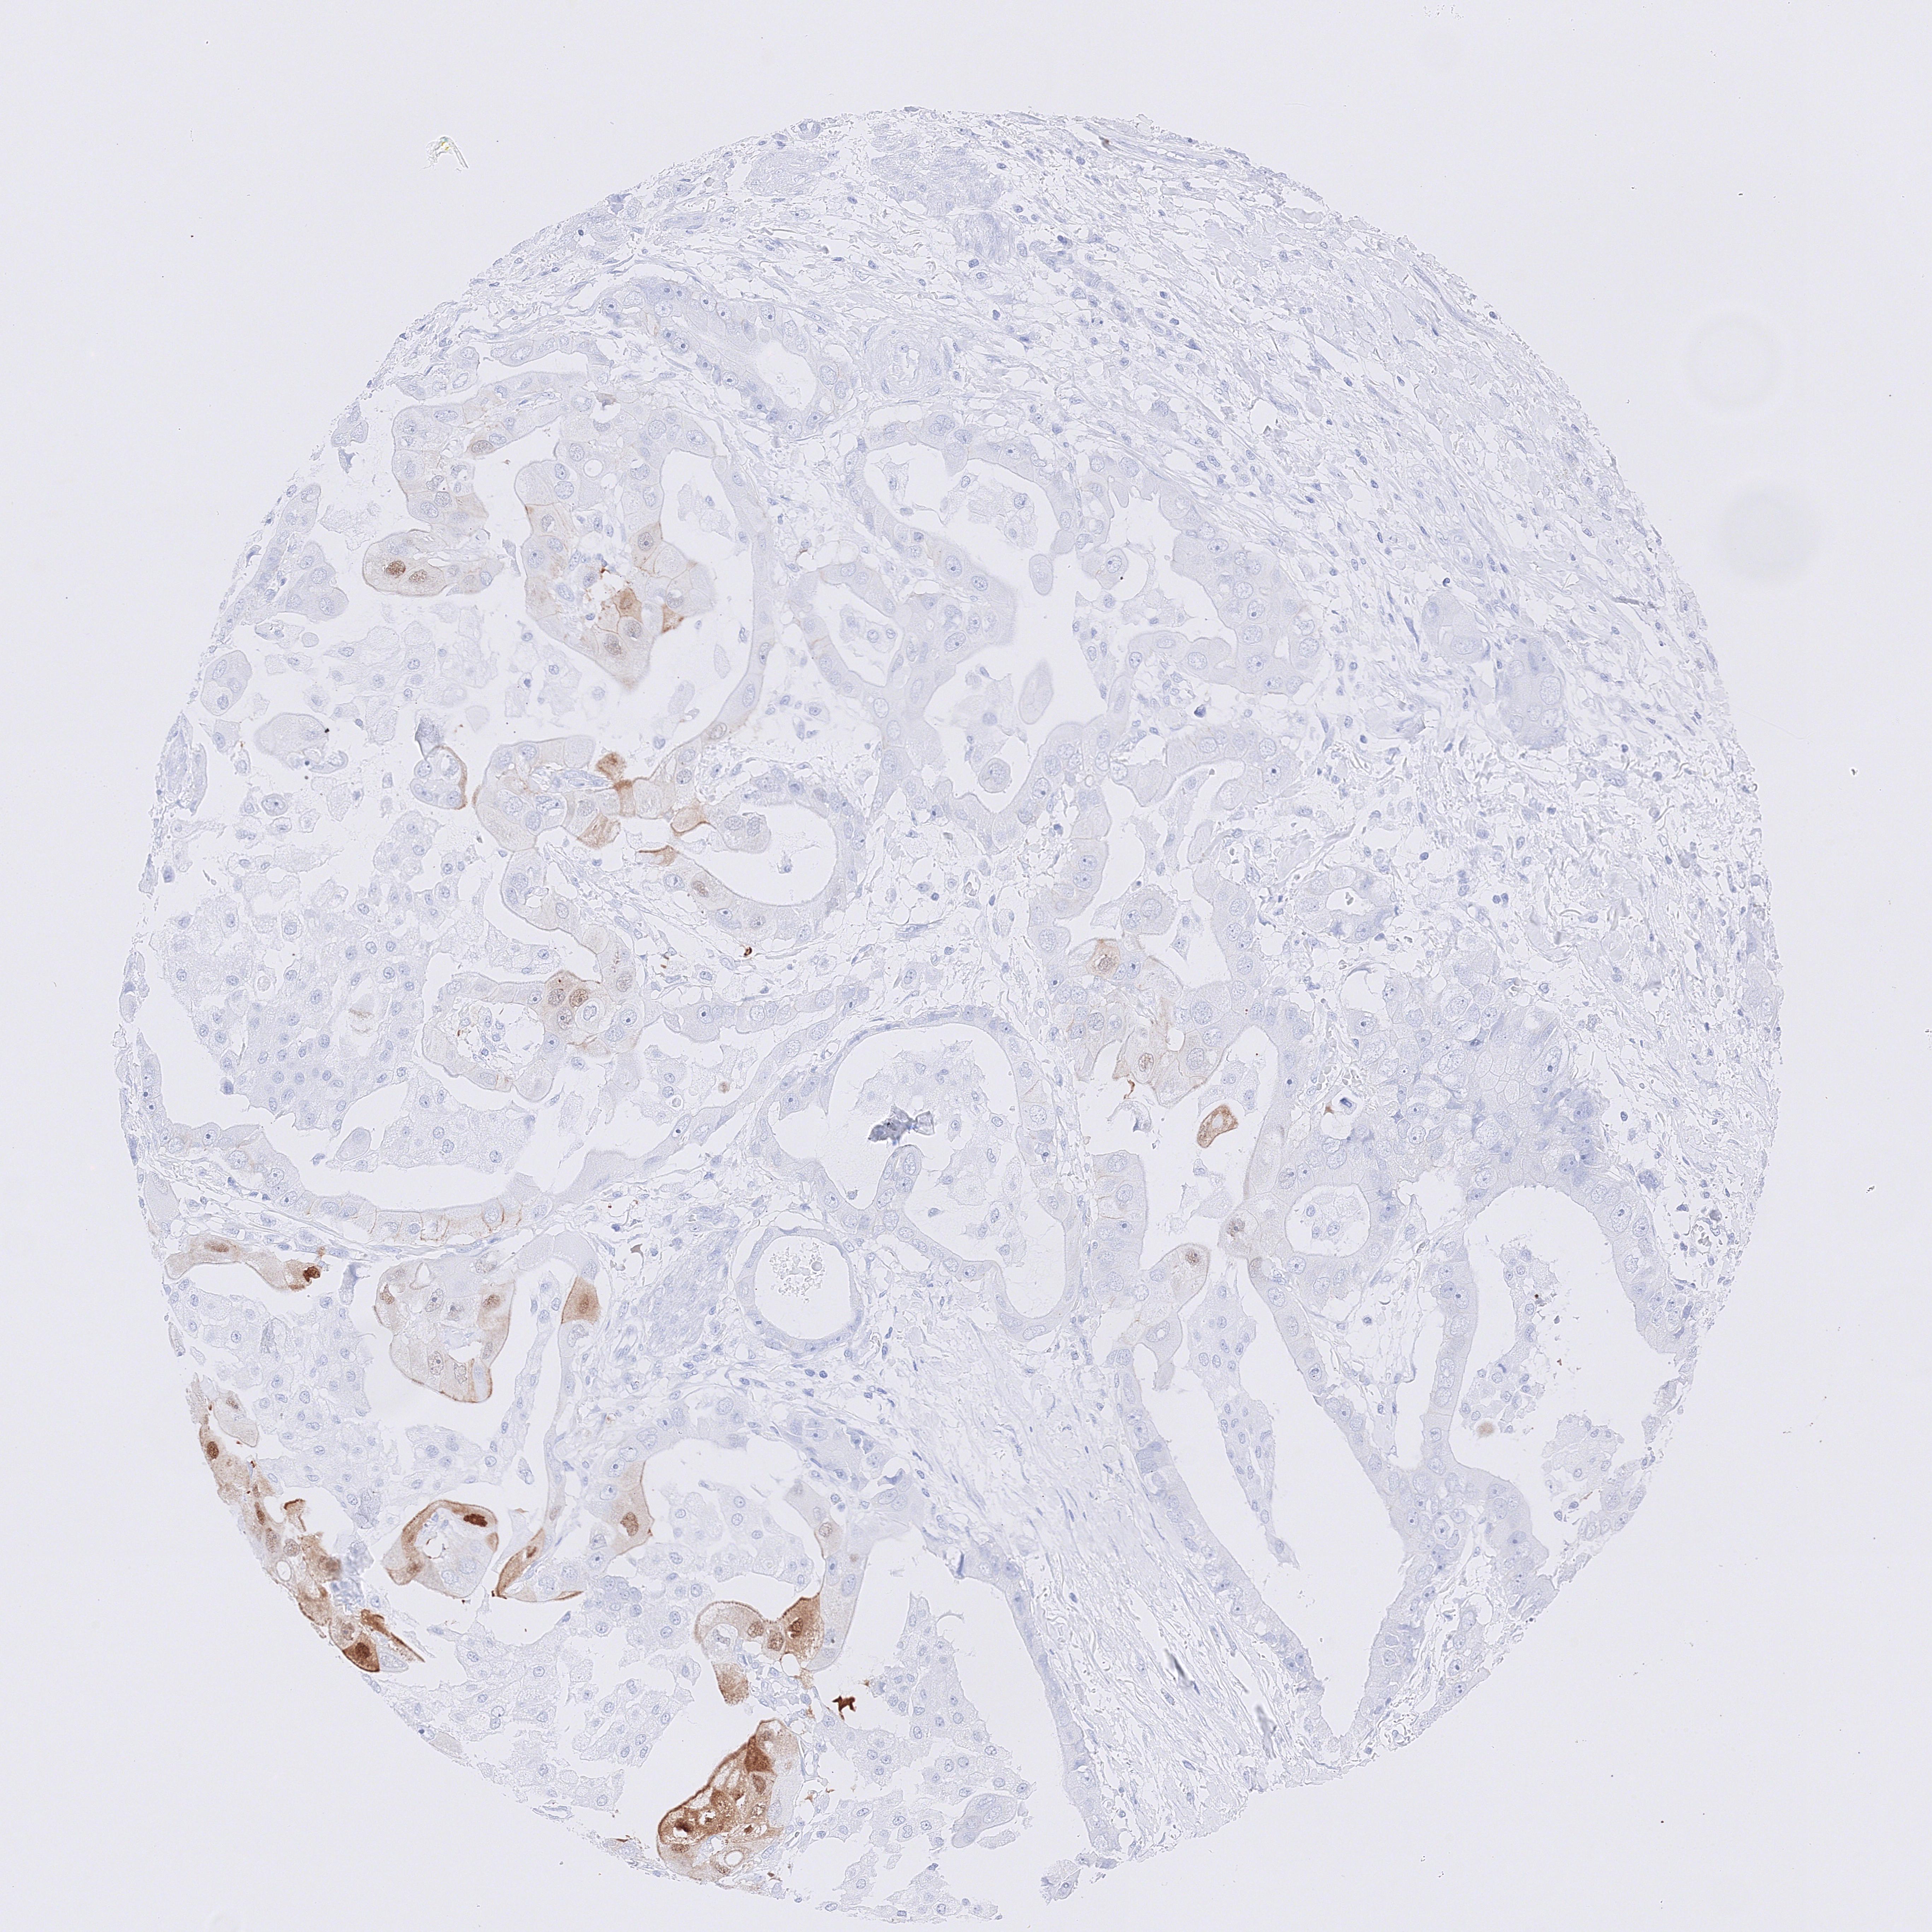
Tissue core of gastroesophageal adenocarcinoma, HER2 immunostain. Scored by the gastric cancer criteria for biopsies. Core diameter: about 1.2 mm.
IHC score: 1+
Interpretation: negative